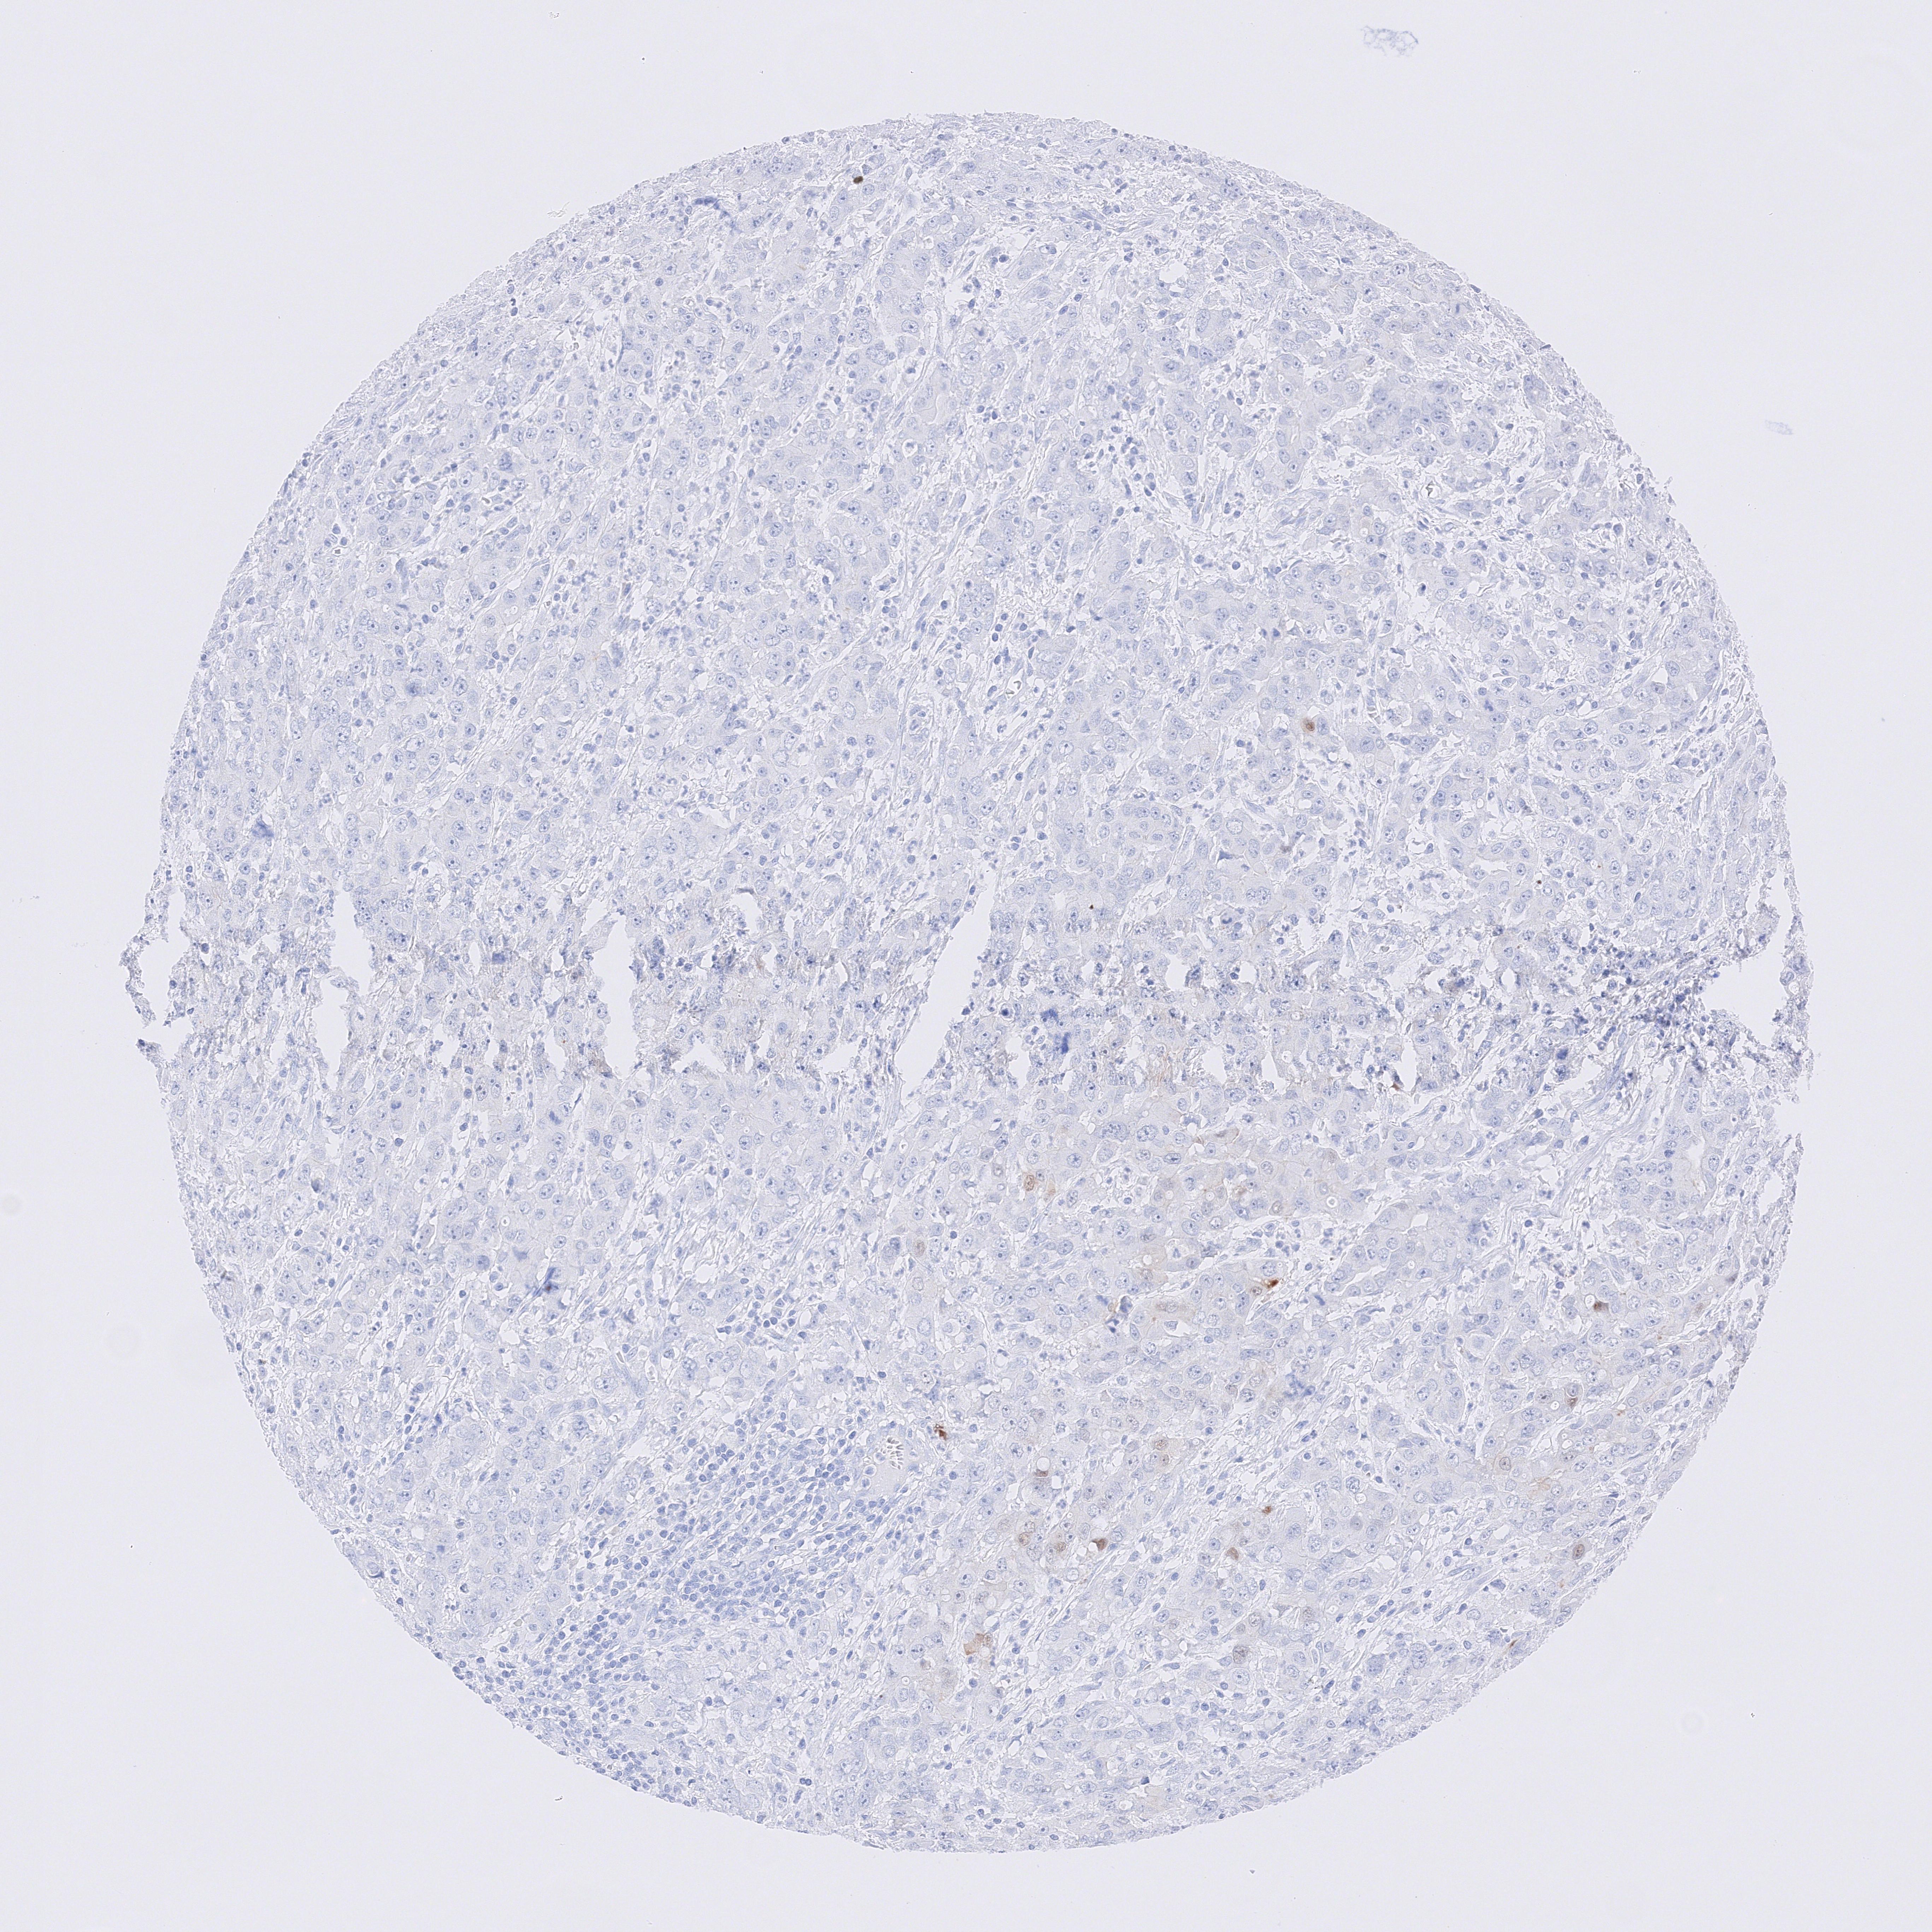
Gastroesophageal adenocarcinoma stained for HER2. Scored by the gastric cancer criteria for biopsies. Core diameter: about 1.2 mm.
{"her2_ihc_score": "0", "interpretation": "negative"}